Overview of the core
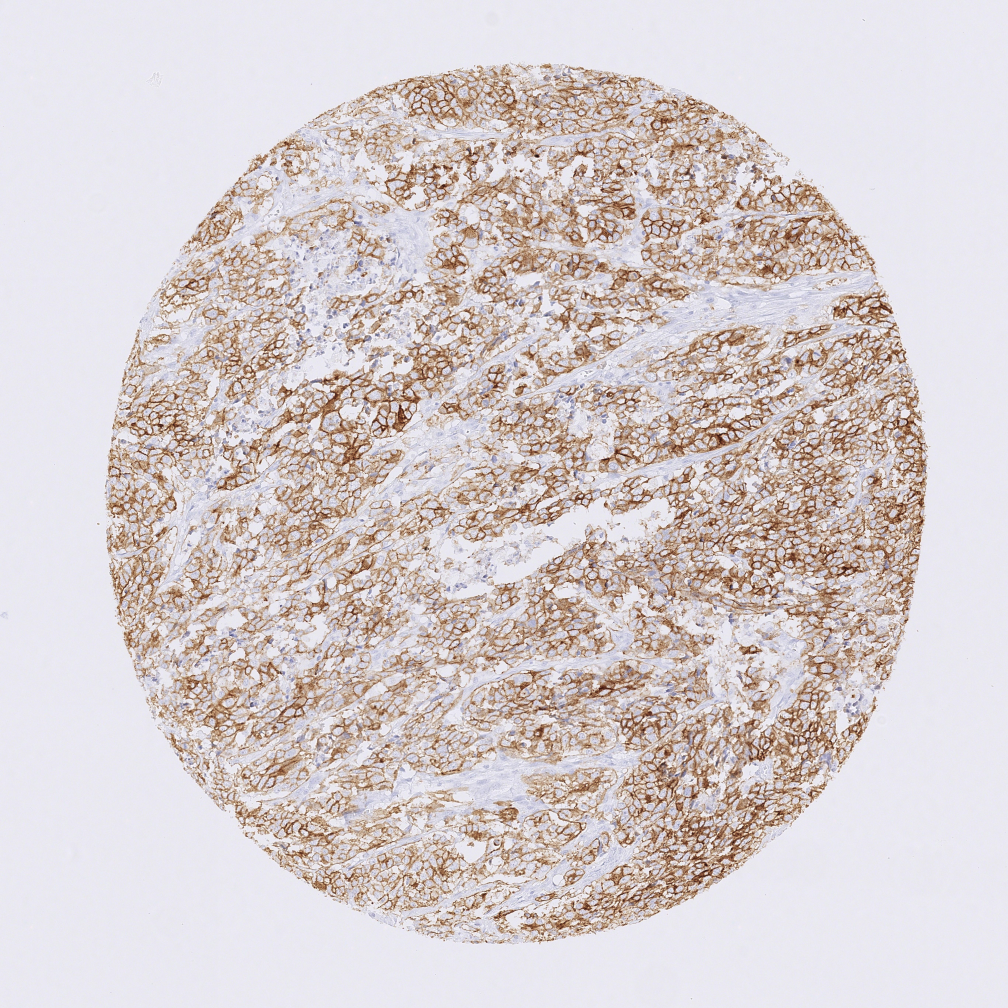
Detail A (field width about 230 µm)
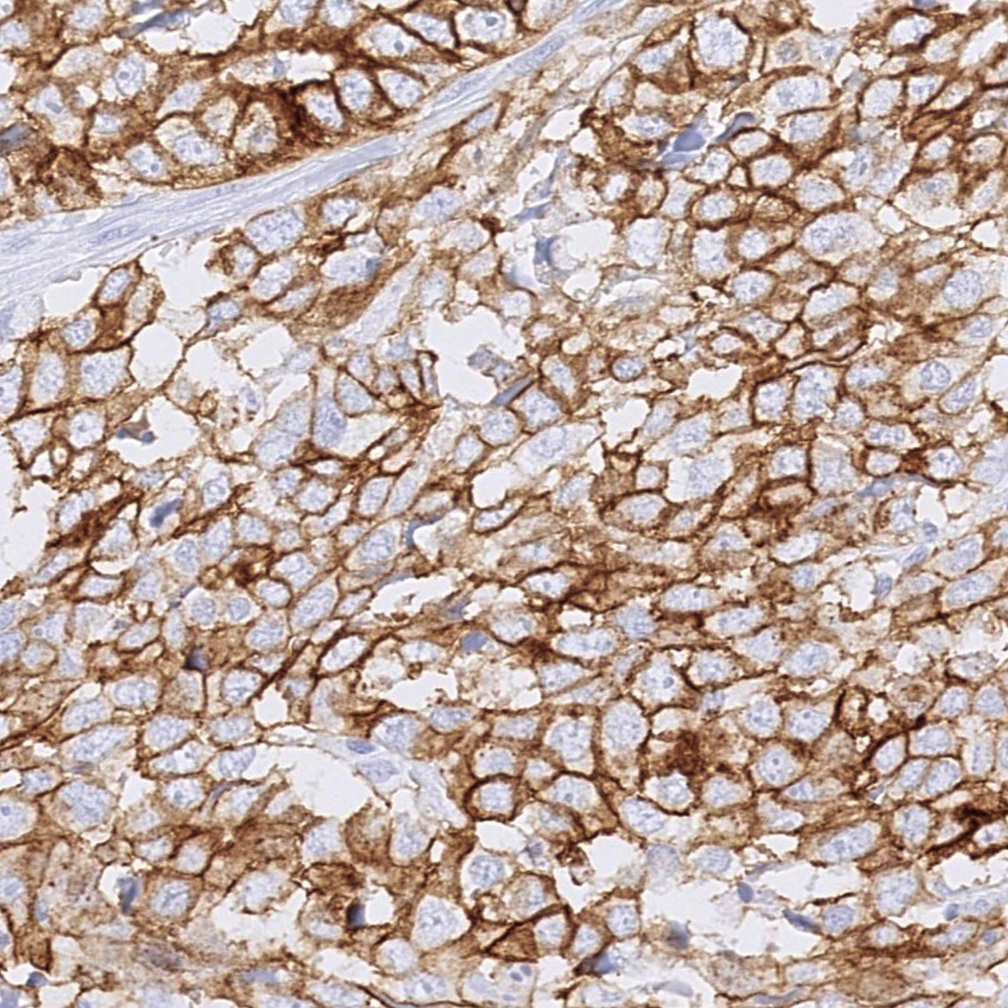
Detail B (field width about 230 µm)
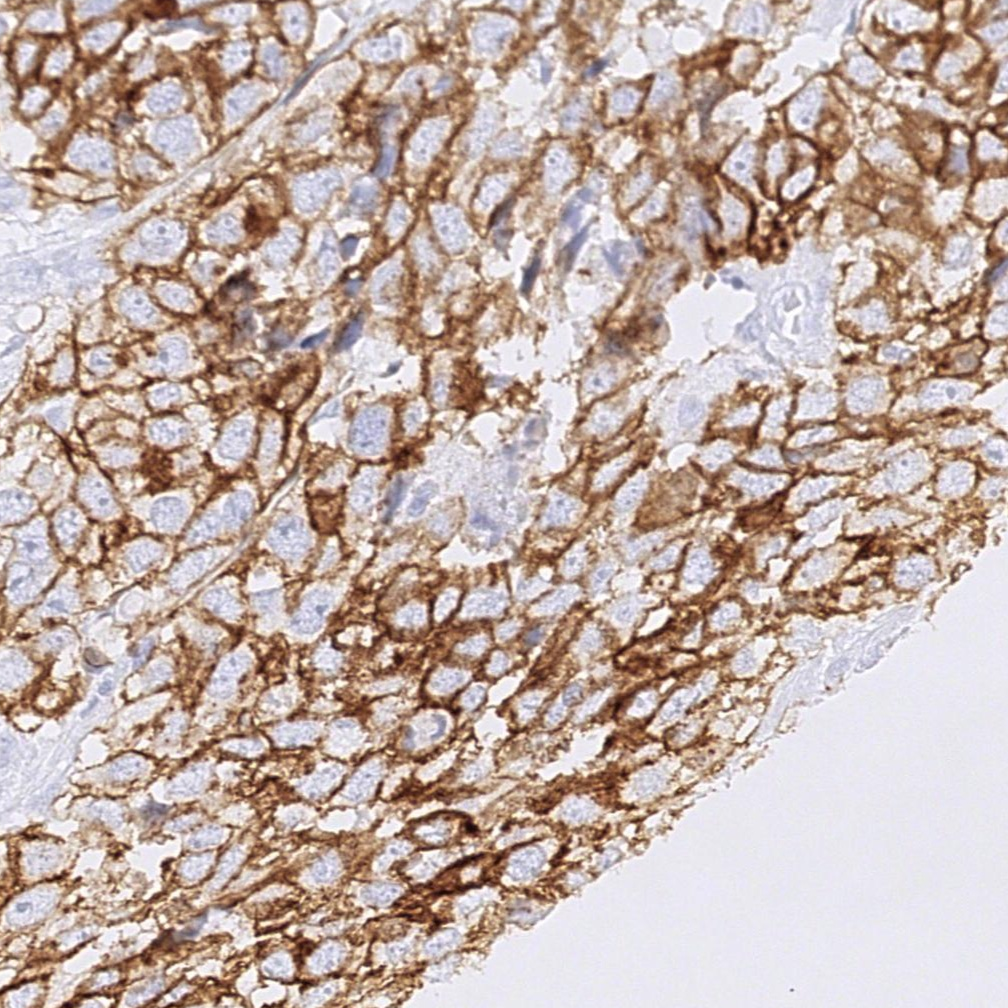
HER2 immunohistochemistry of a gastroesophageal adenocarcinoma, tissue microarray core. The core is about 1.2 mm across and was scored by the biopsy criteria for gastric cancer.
HER2 score: 3+
Interpretation: positive